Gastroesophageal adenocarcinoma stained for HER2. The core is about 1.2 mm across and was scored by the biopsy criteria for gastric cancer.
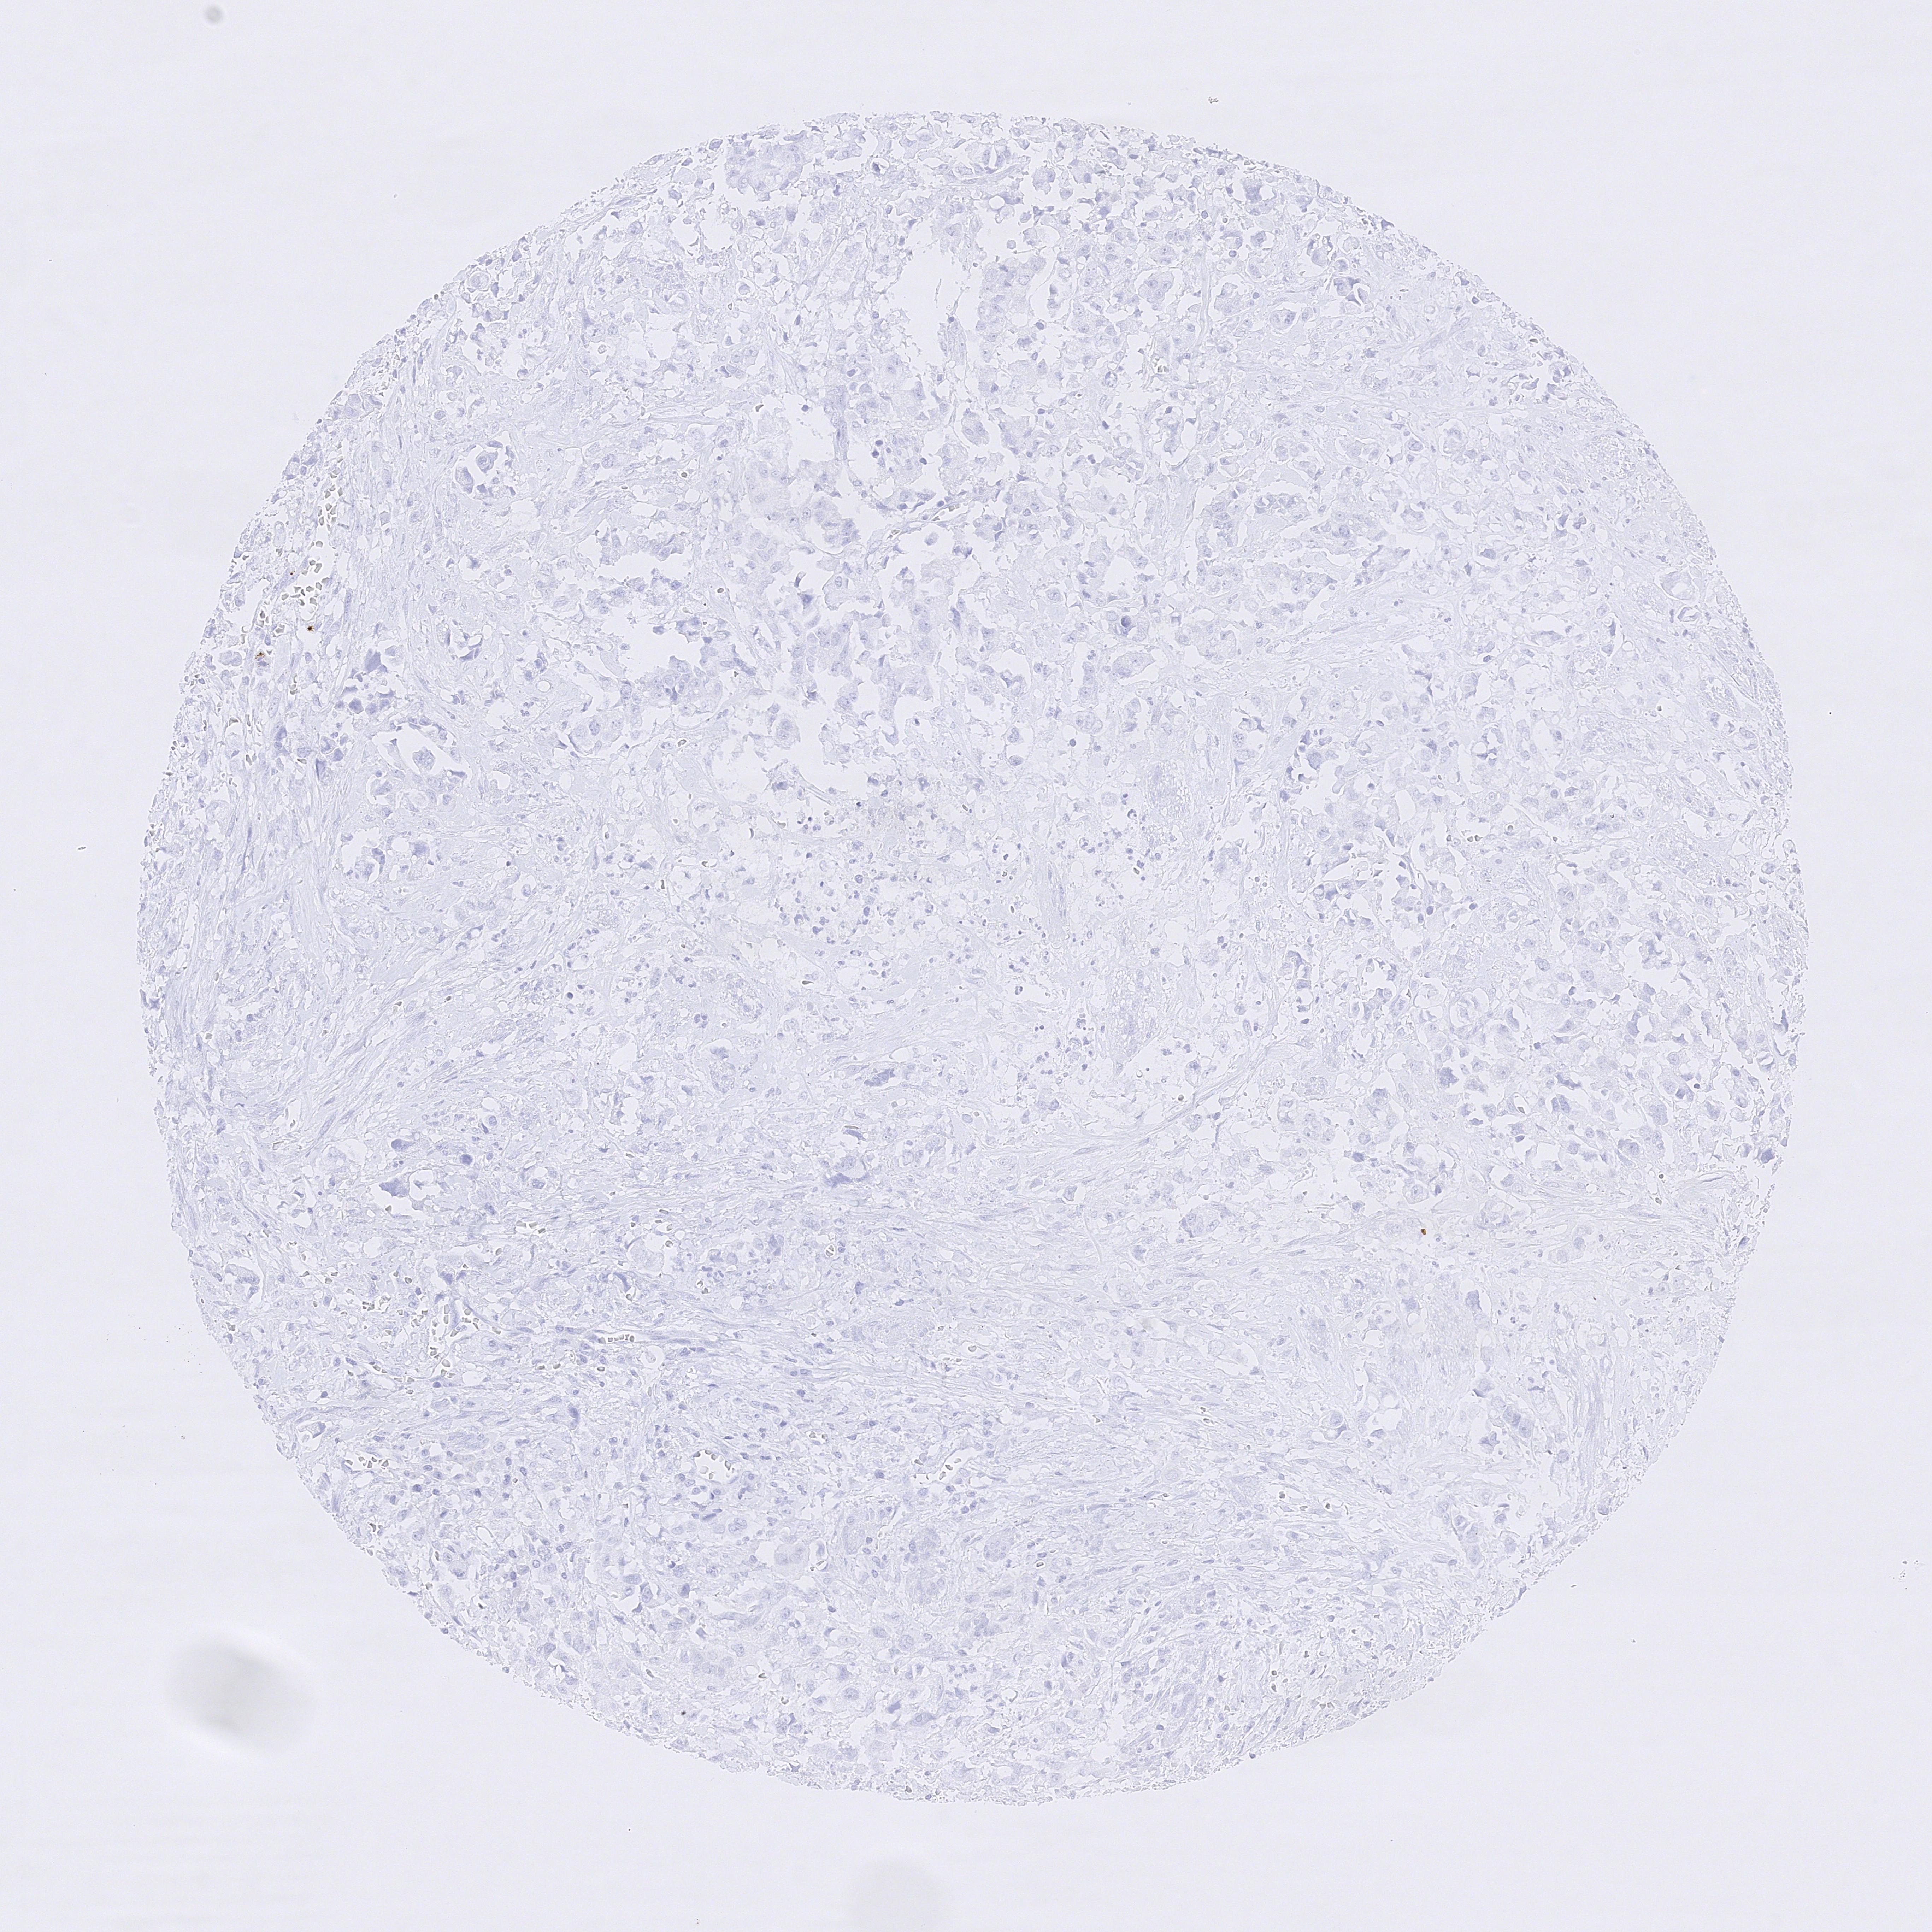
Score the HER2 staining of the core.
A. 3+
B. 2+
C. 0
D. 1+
C. 0